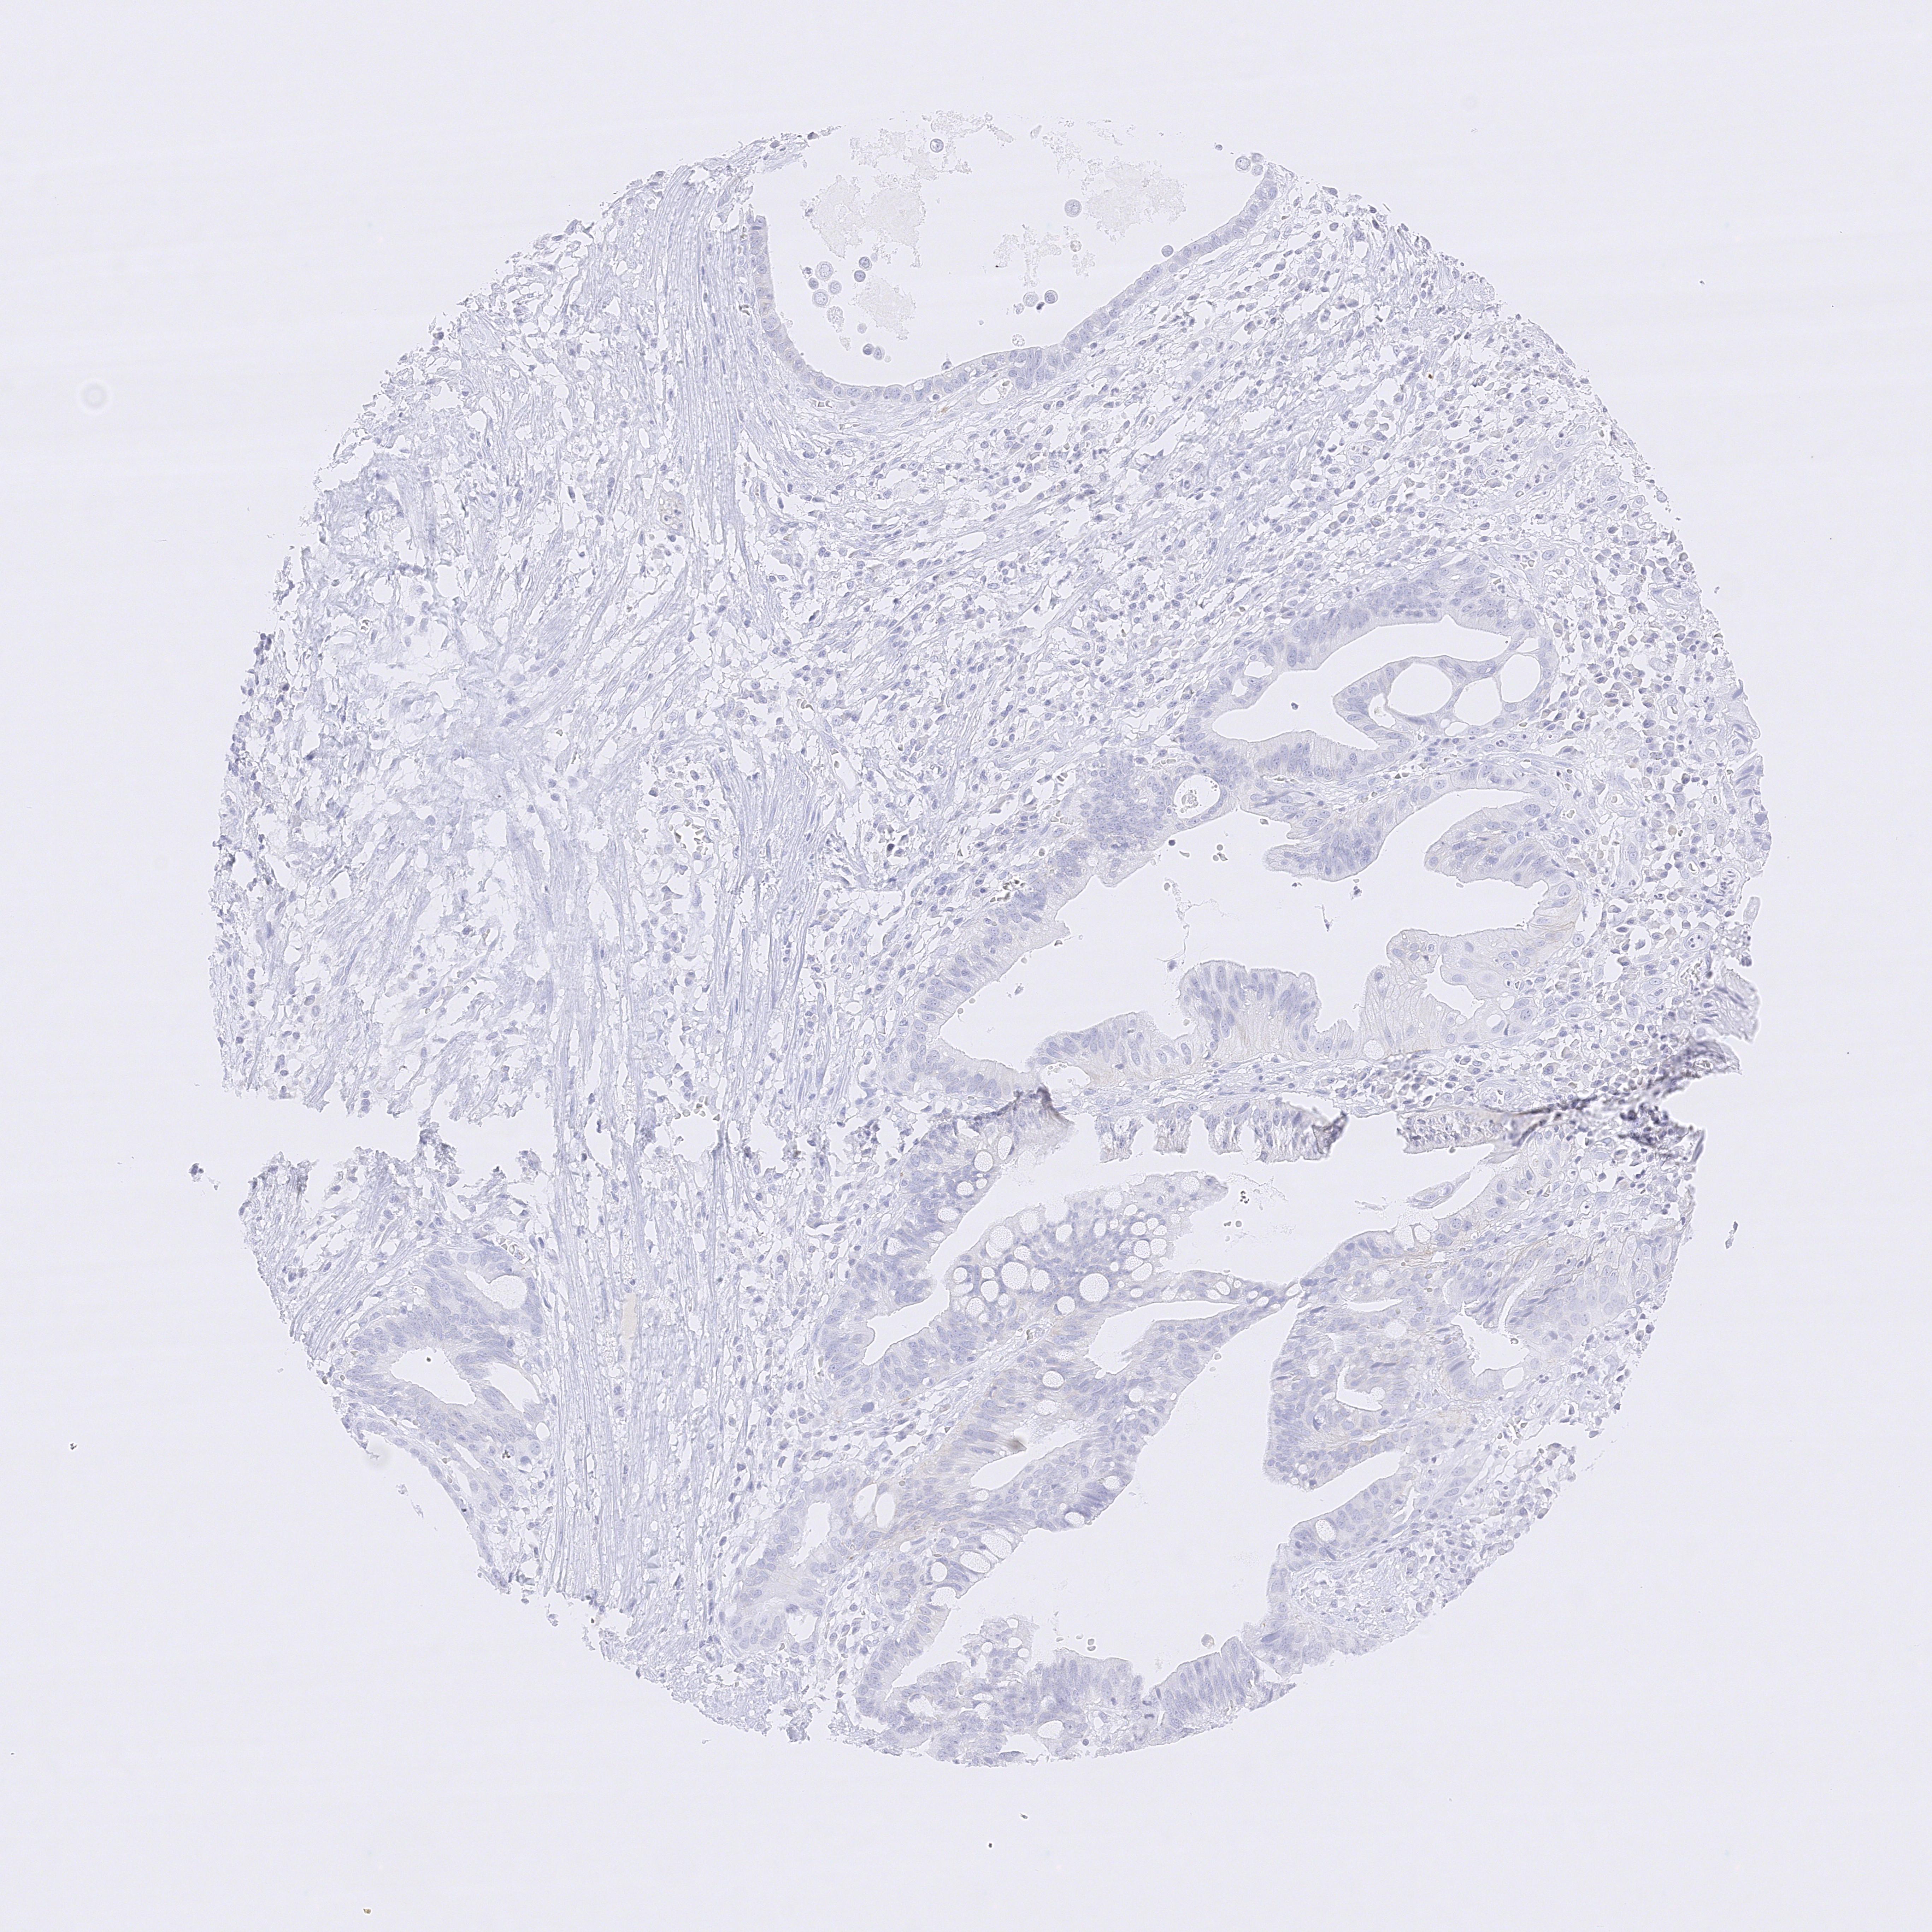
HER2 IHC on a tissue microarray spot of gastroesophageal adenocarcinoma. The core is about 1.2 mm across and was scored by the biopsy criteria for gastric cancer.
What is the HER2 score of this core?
IHC score: 0, negative. This score means no membrane staining, or staining in fewer than 5 tumor cells.